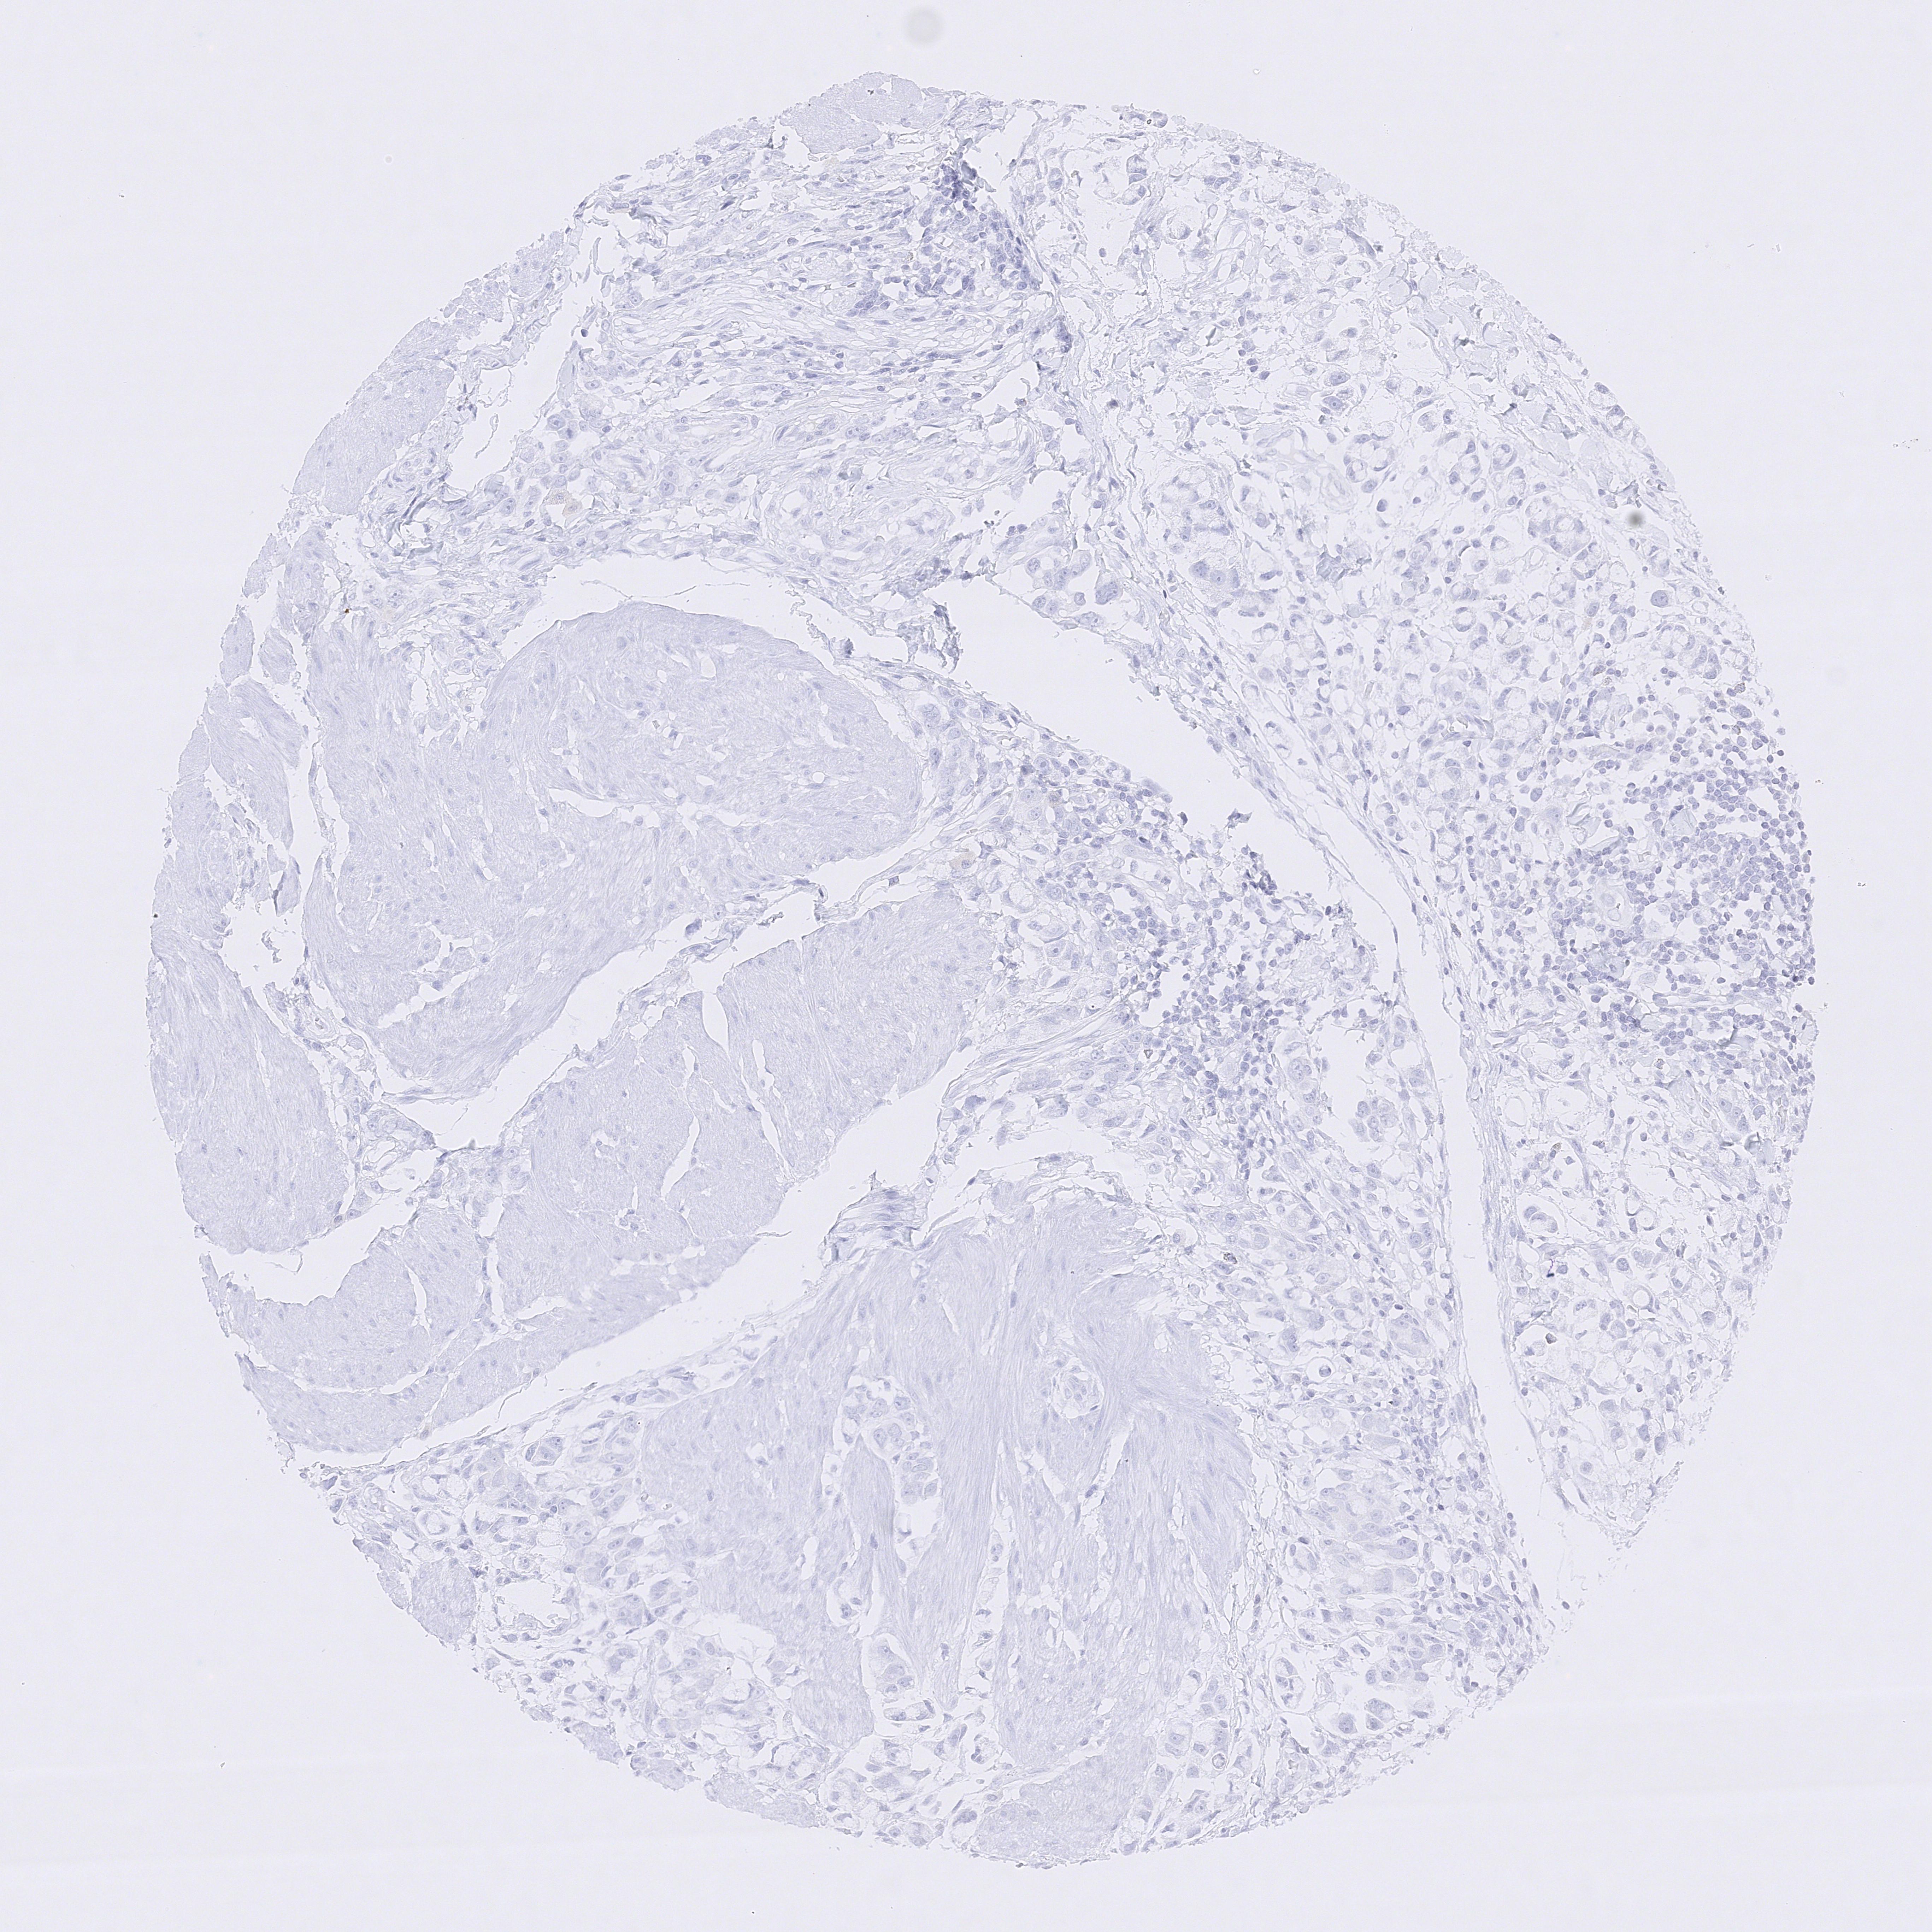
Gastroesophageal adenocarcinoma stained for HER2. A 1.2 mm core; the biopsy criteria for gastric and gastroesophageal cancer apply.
HER2 score: 0
Interpretation: negative